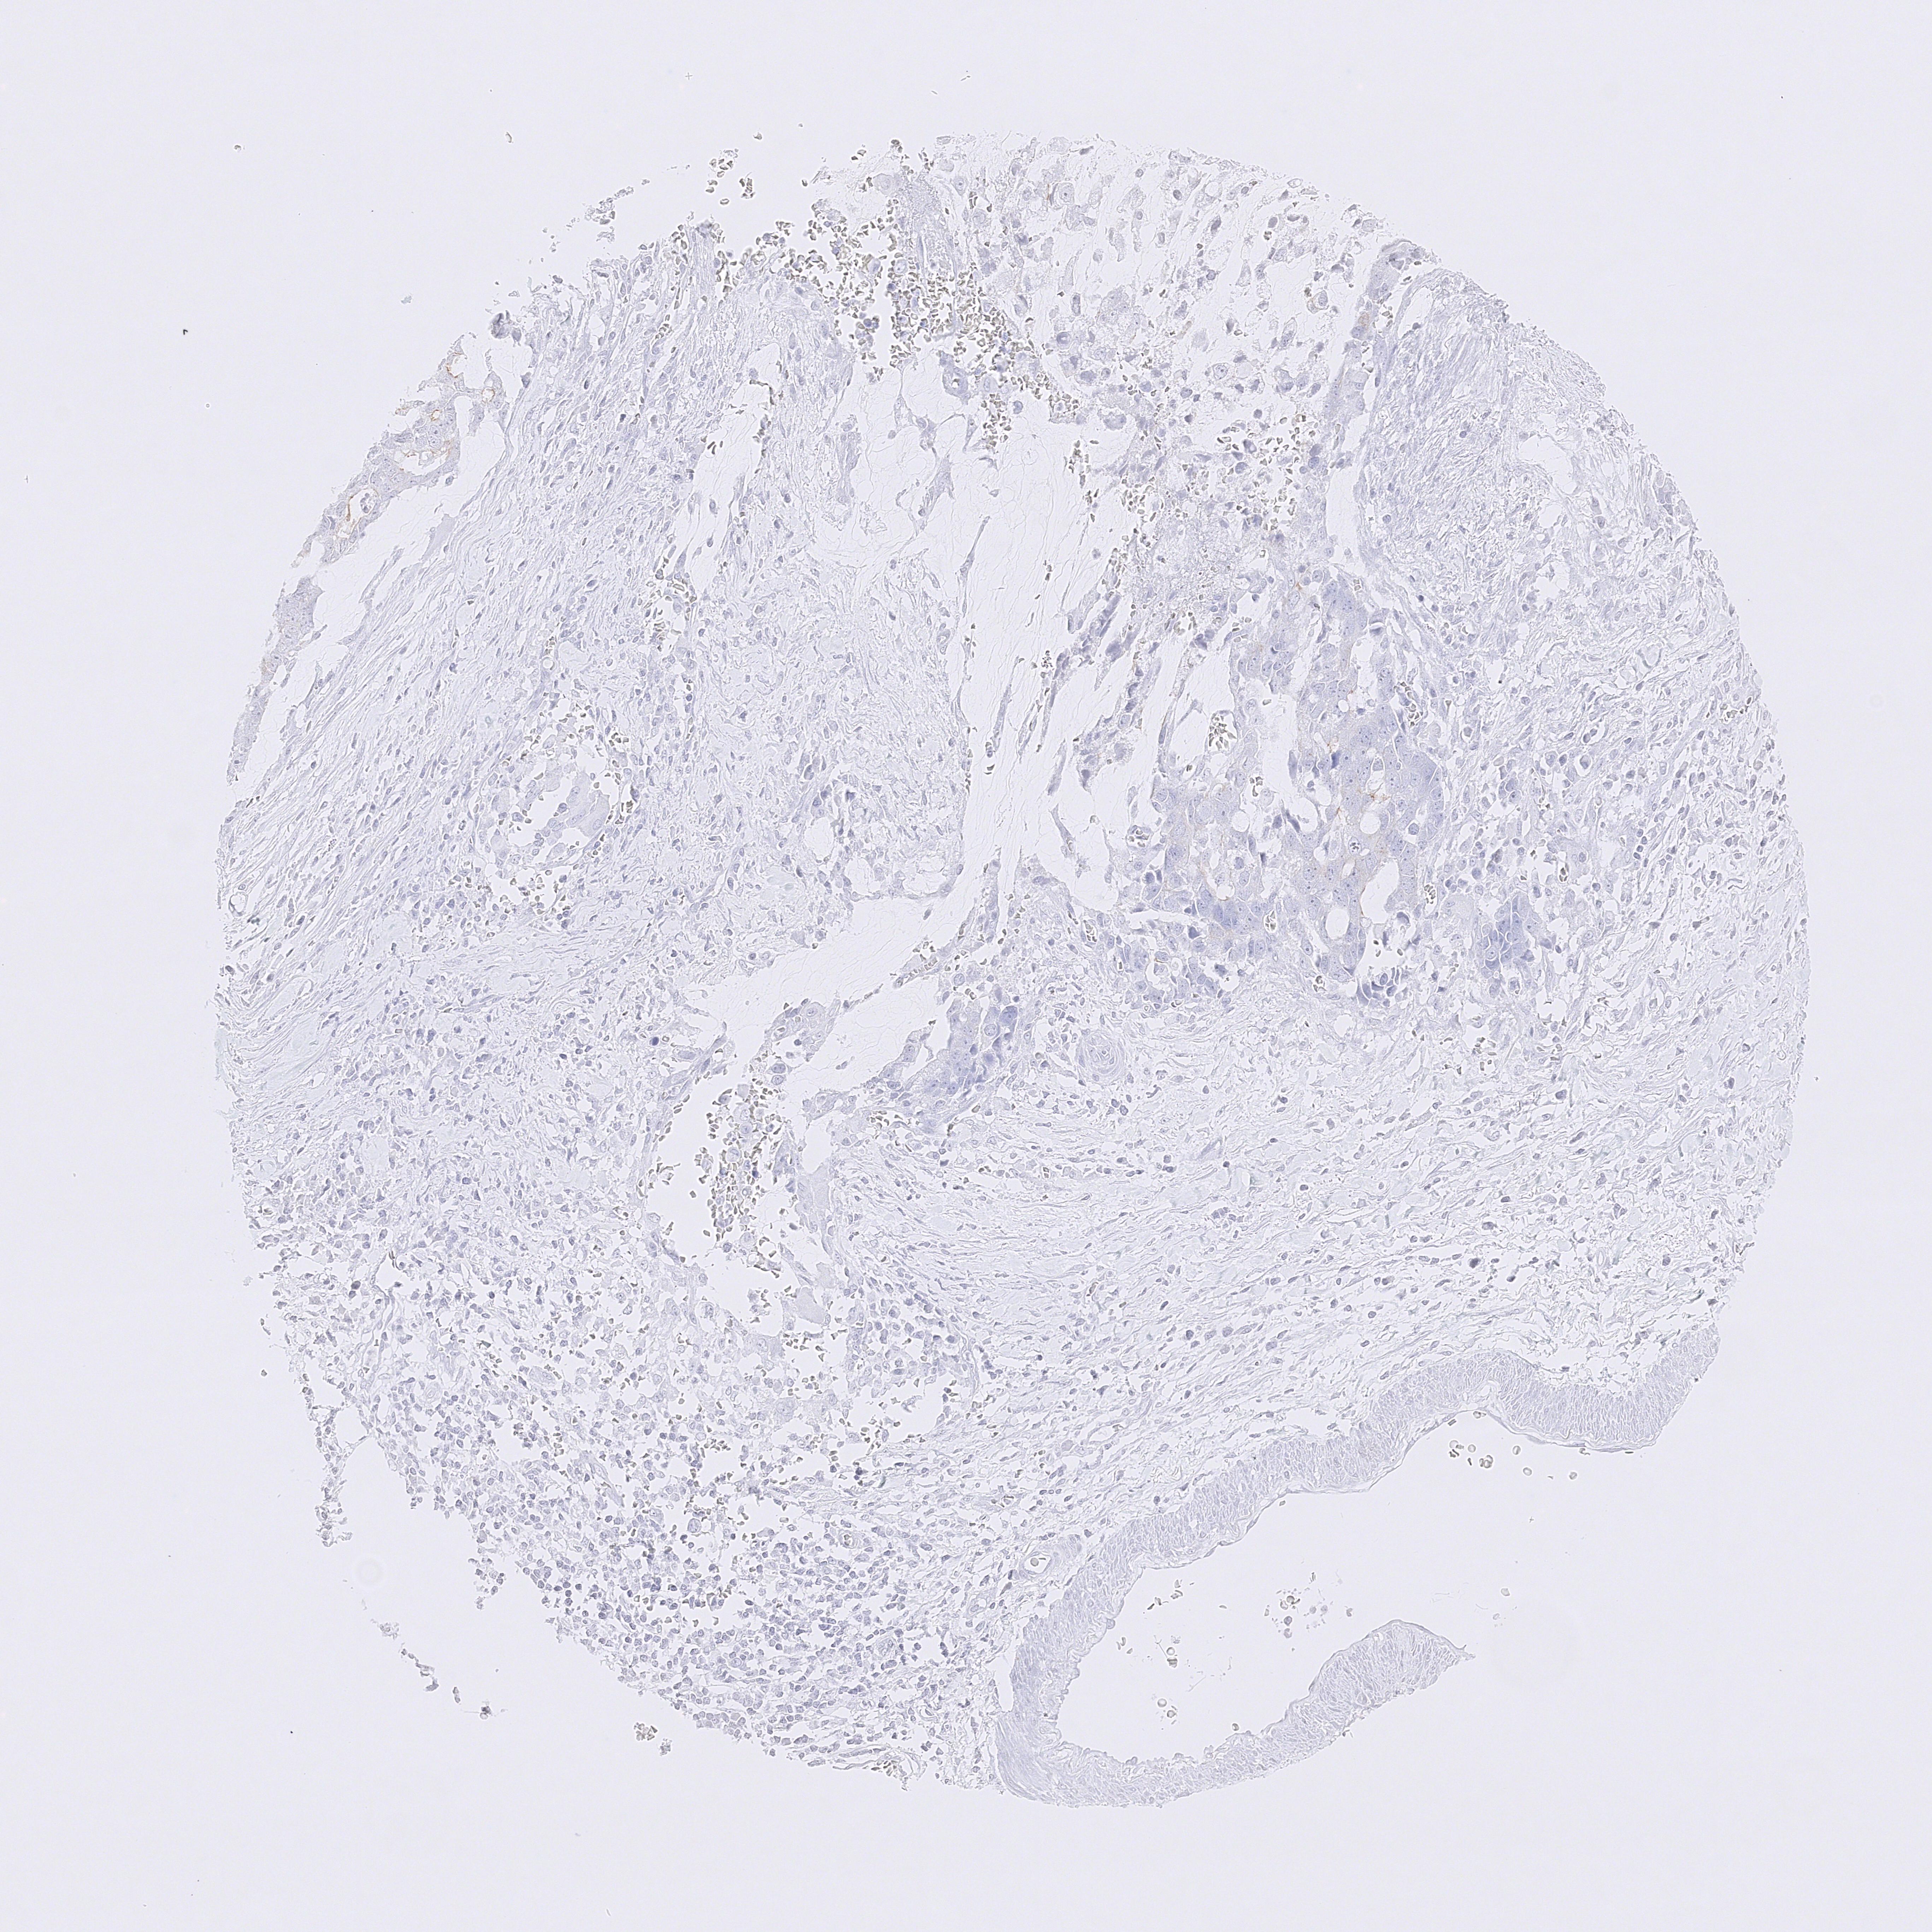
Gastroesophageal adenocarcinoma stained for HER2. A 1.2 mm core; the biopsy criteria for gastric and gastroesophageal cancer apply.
HER2 IHC score: 0 (negative).